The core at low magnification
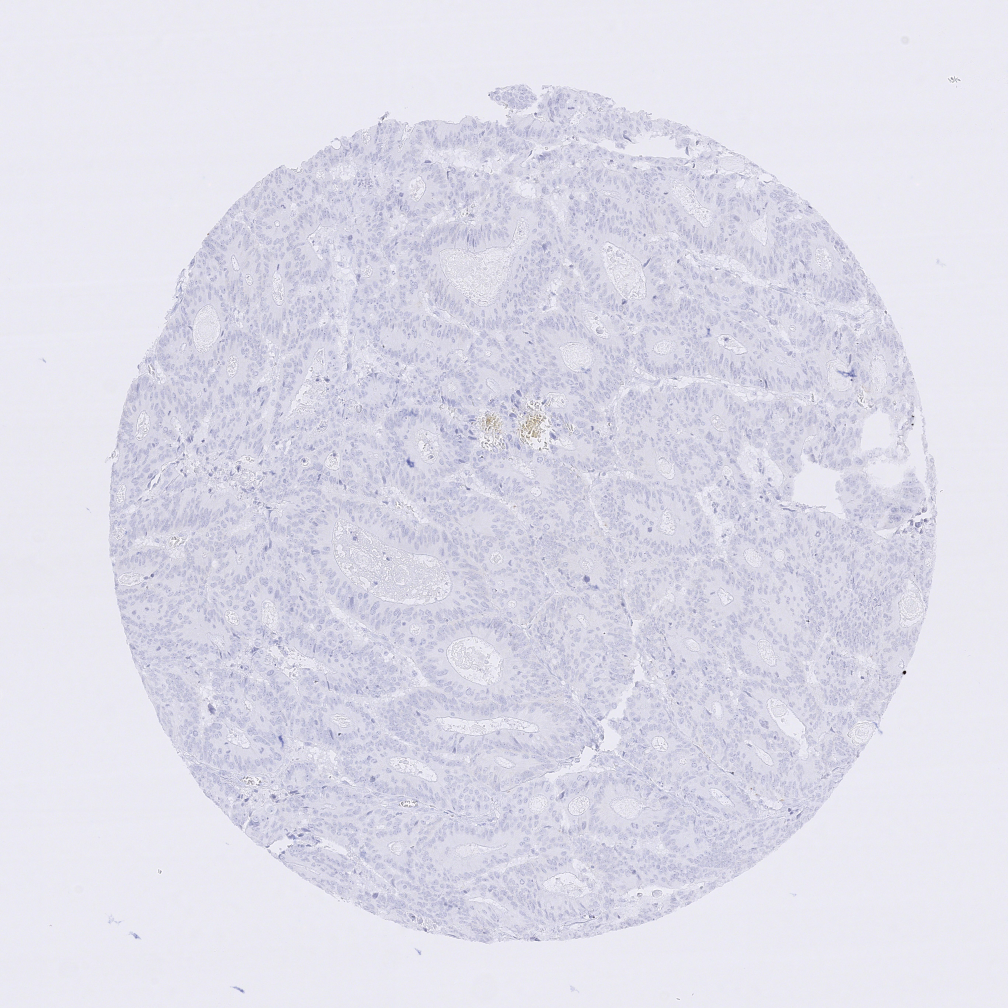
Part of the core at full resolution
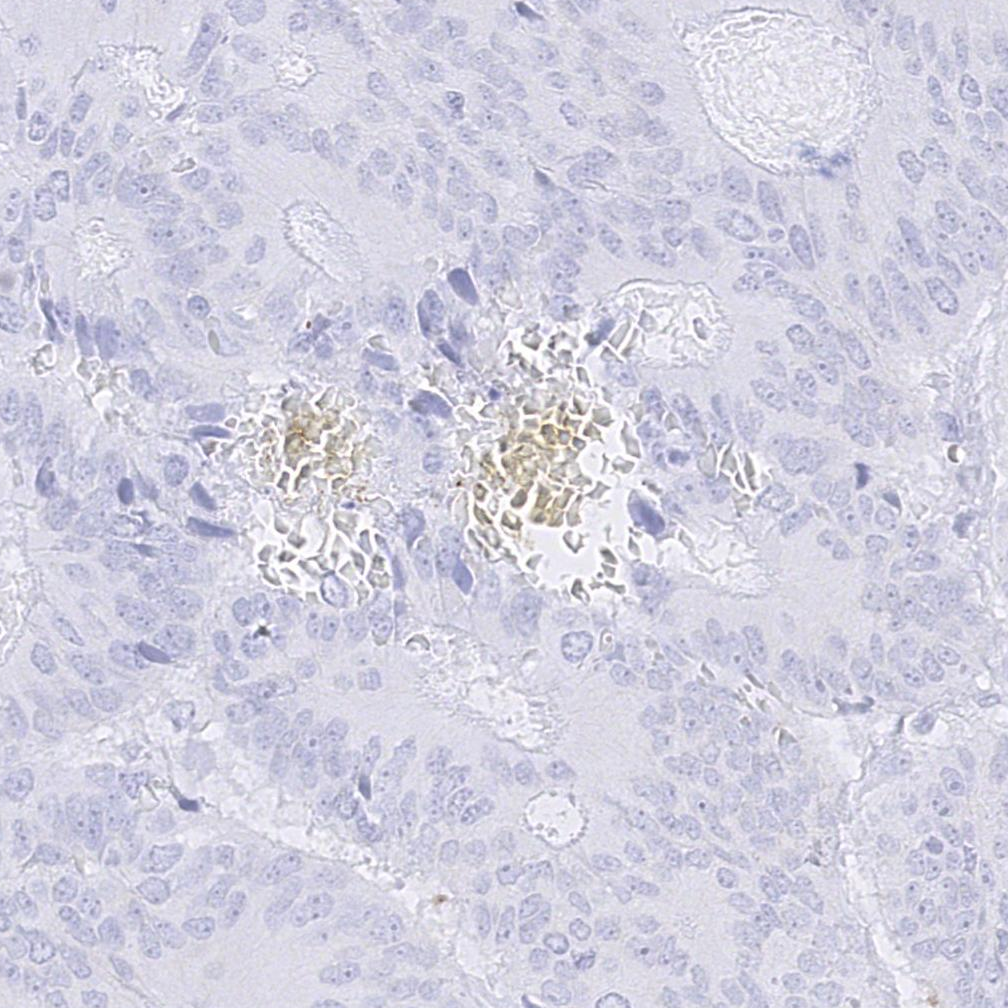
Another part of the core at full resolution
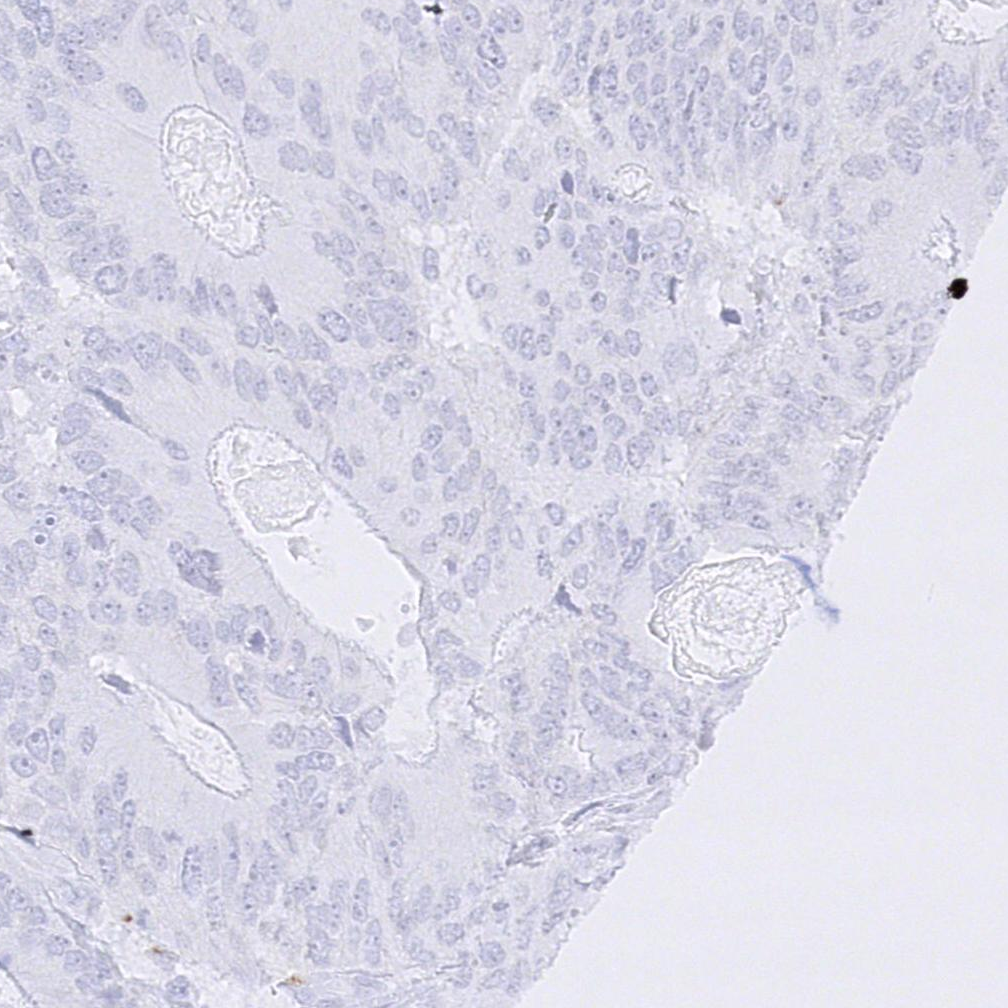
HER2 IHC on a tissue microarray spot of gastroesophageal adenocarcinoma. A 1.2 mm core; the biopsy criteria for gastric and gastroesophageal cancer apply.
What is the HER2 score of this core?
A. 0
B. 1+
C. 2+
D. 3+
A. 0